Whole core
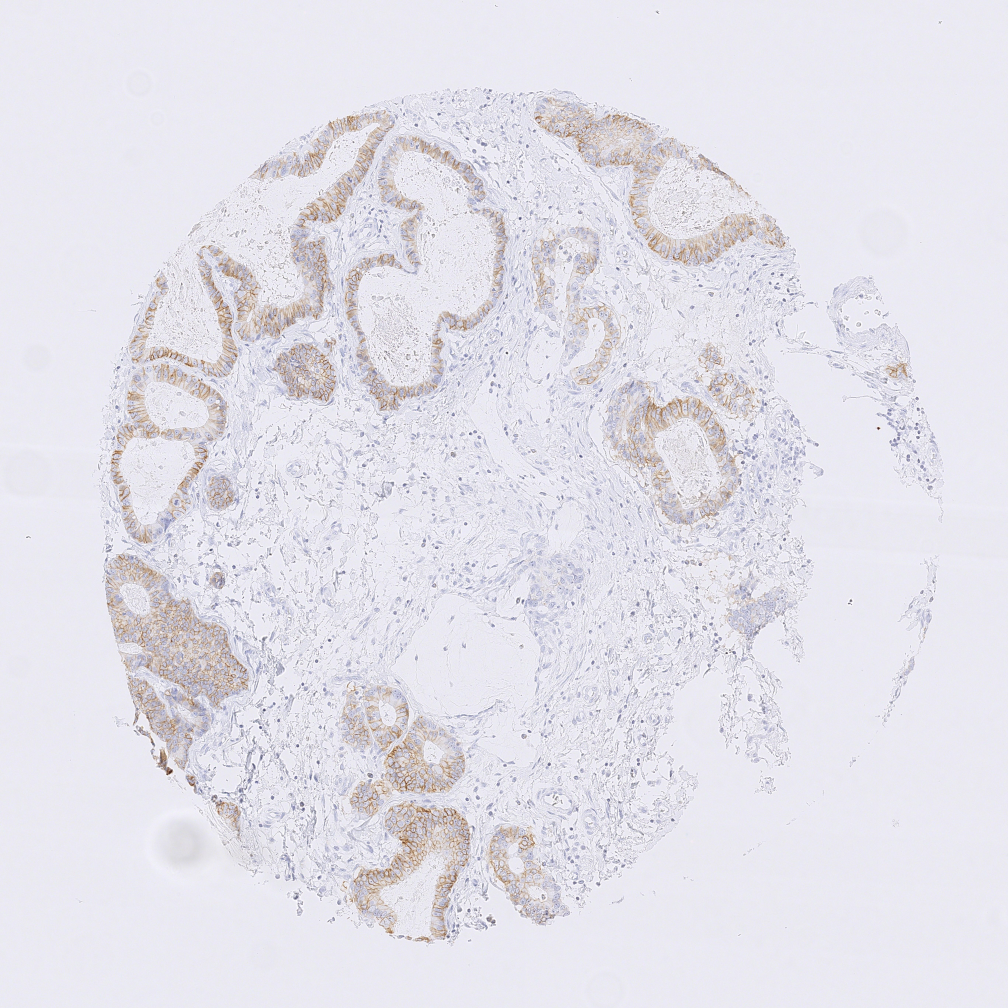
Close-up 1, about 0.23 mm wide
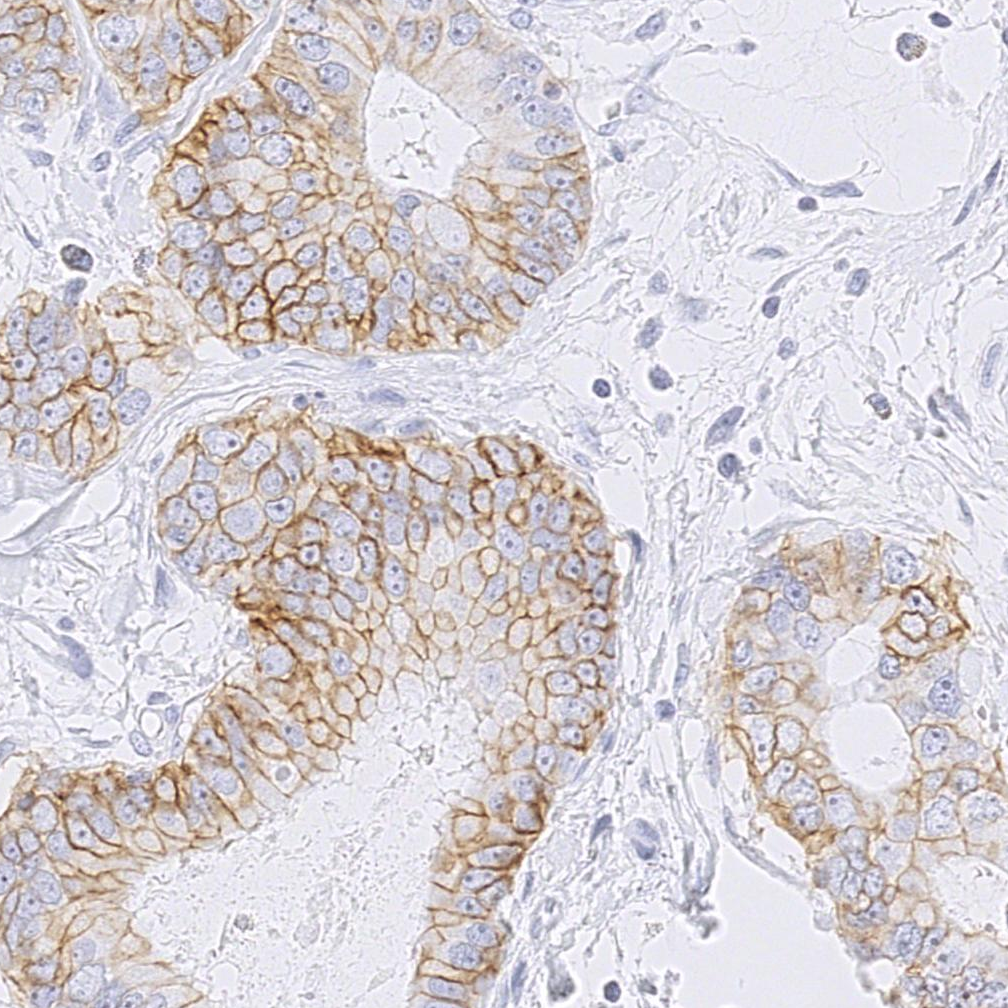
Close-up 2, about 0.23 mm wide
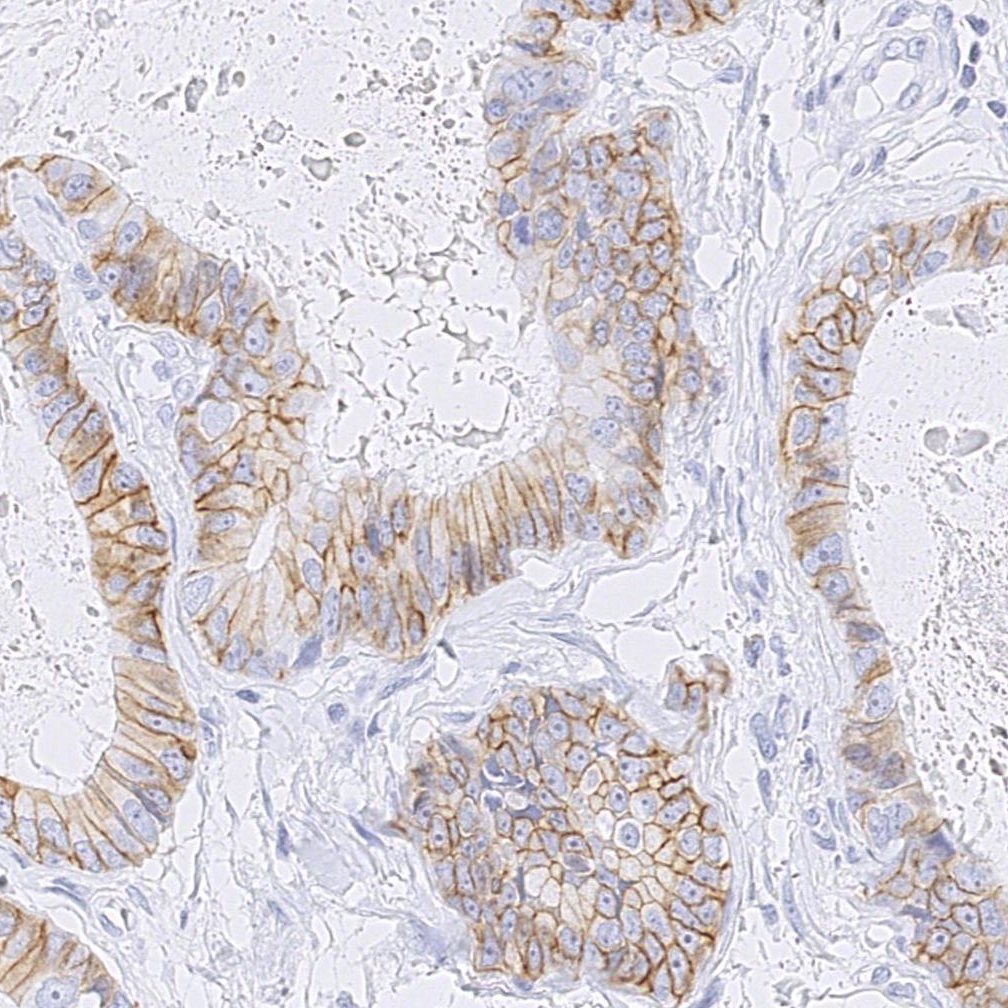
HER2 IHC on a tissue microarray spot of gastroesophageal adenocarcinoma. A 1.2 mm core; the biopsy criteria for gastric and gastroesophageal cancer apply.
HER2 score: 3+
Interpretation: positive